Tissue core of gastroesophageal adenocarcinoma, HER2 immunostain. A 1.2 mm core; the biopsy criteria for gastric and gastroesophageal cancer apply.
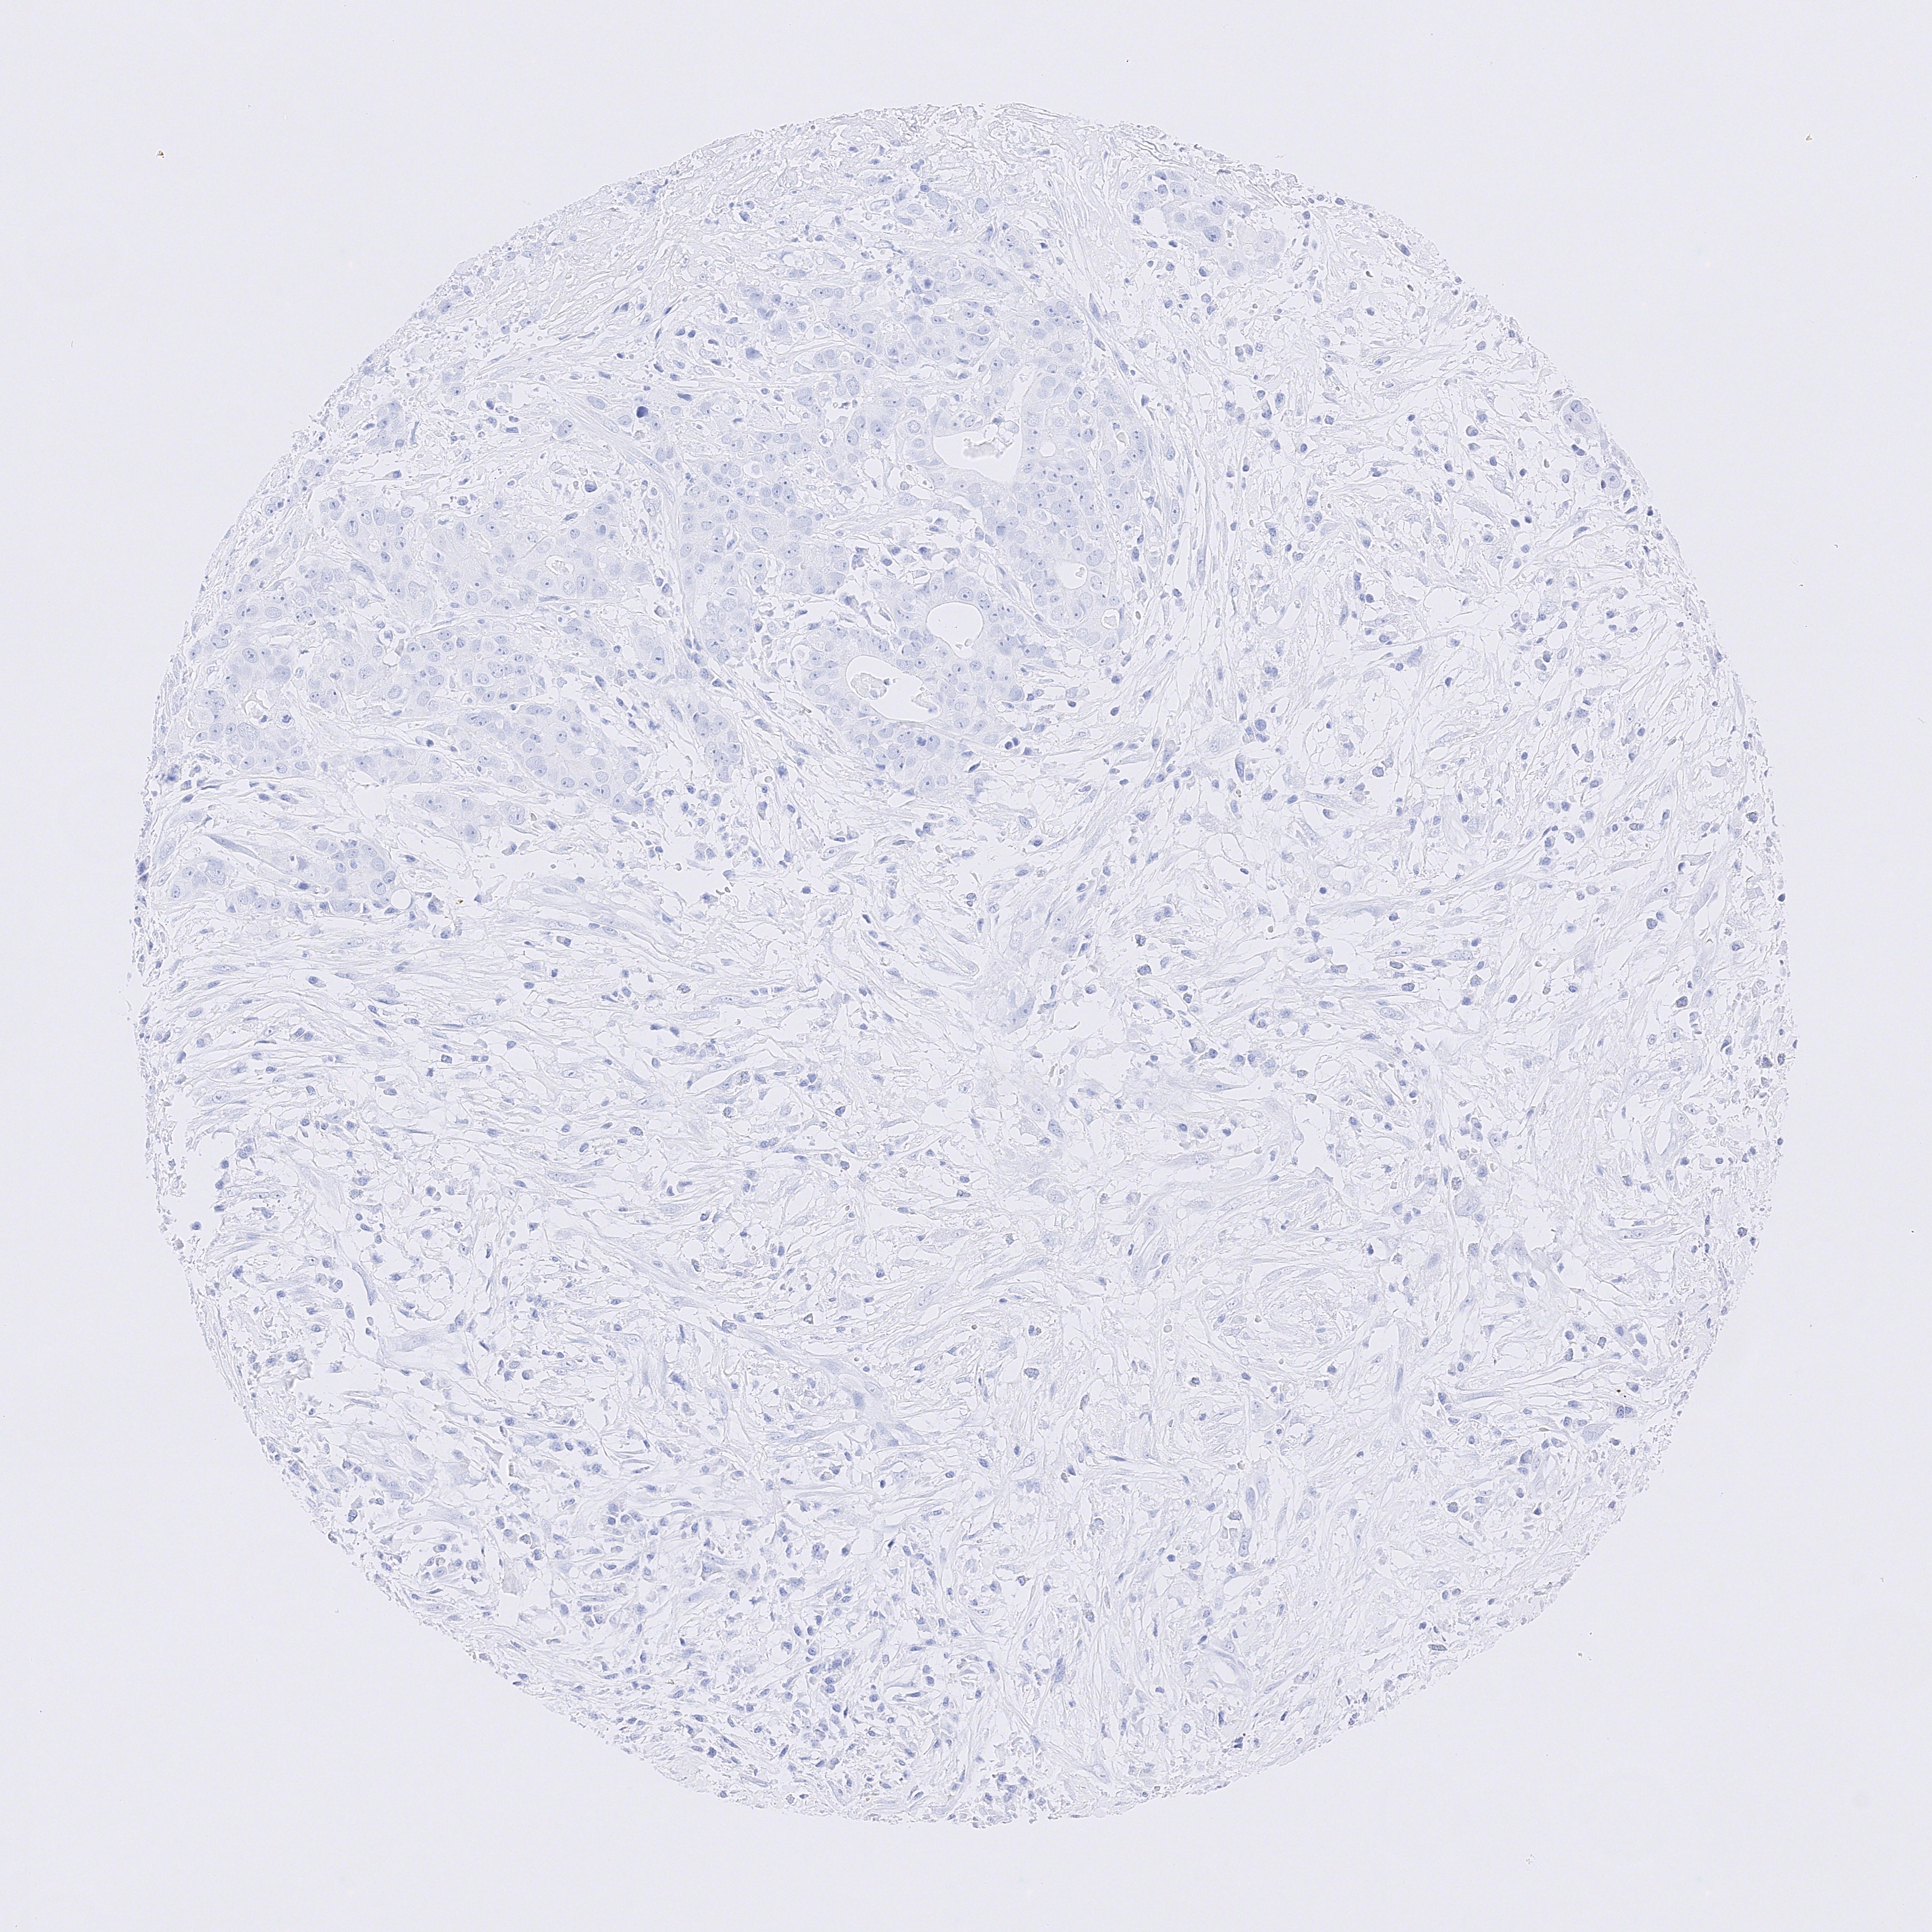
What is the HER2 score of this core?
HER2 score: 0, negative. This score means no group of 5 or more tumor cells with membrane staining.